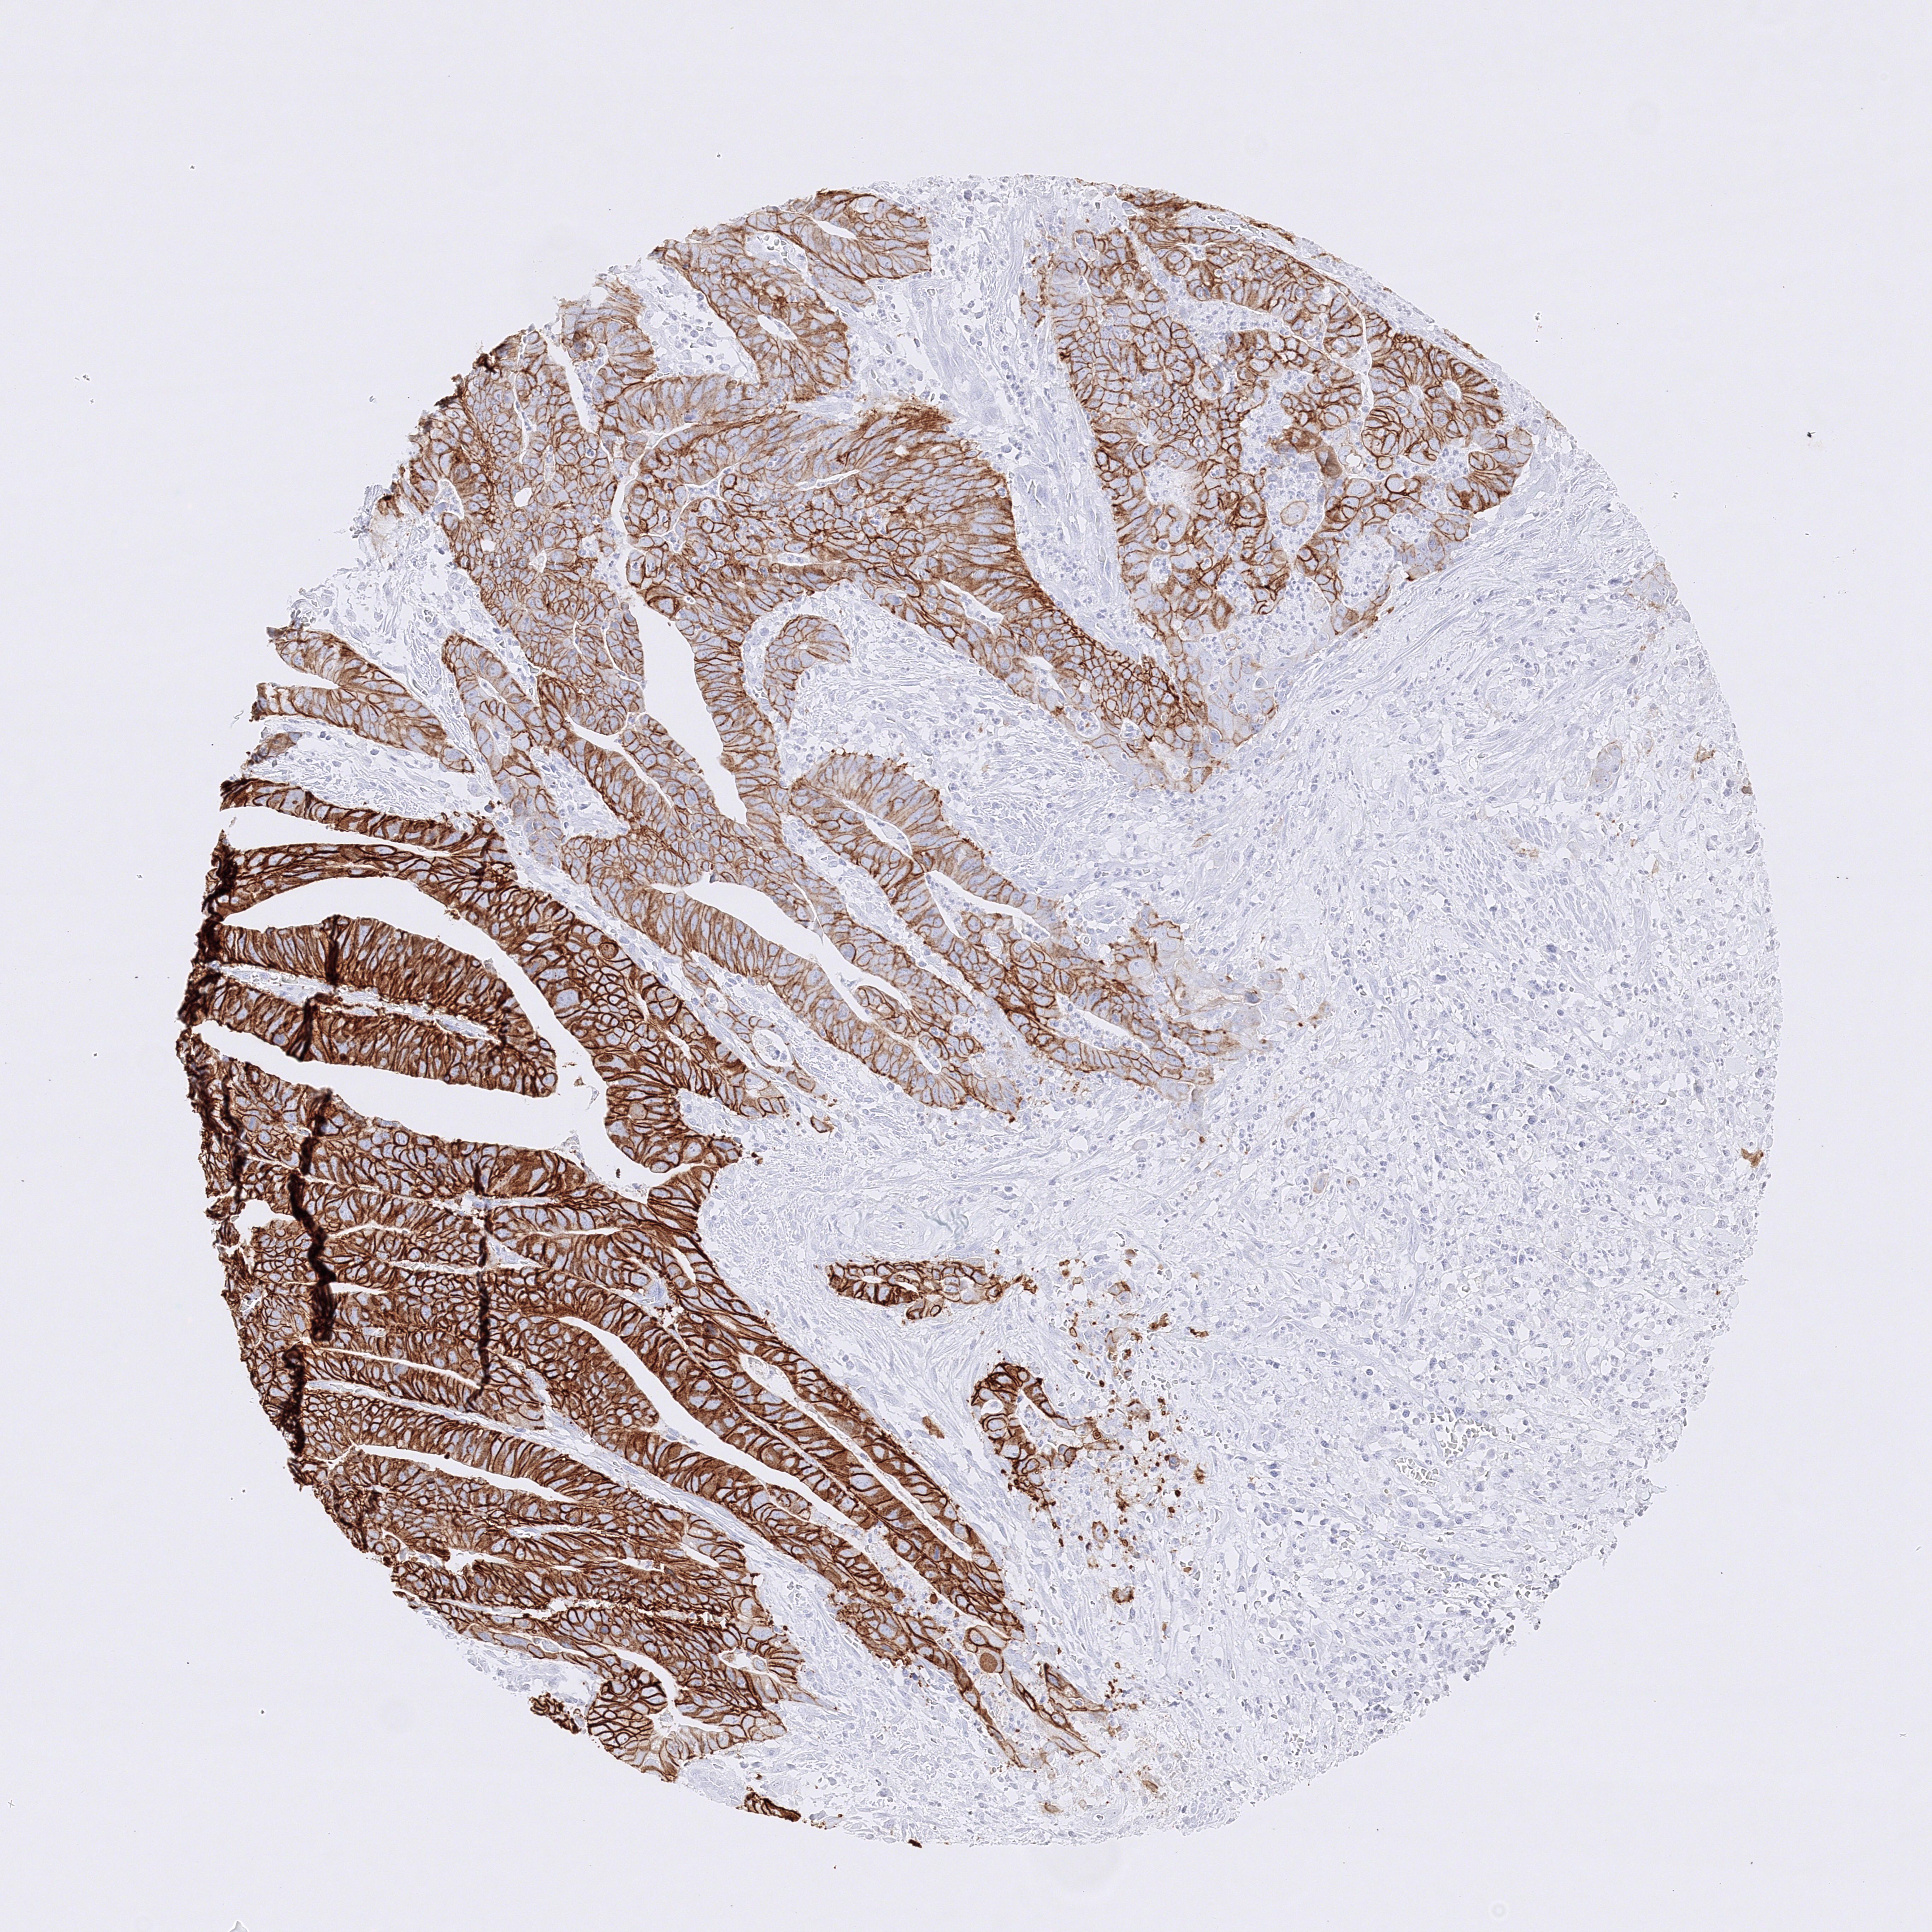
HER2 immunohistochemistry of a gastroesophageal adenocarcinoma, tissue microarray core.
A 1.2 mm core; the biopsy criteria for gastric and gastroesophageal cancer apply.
HER2 score: 3+ (positive).